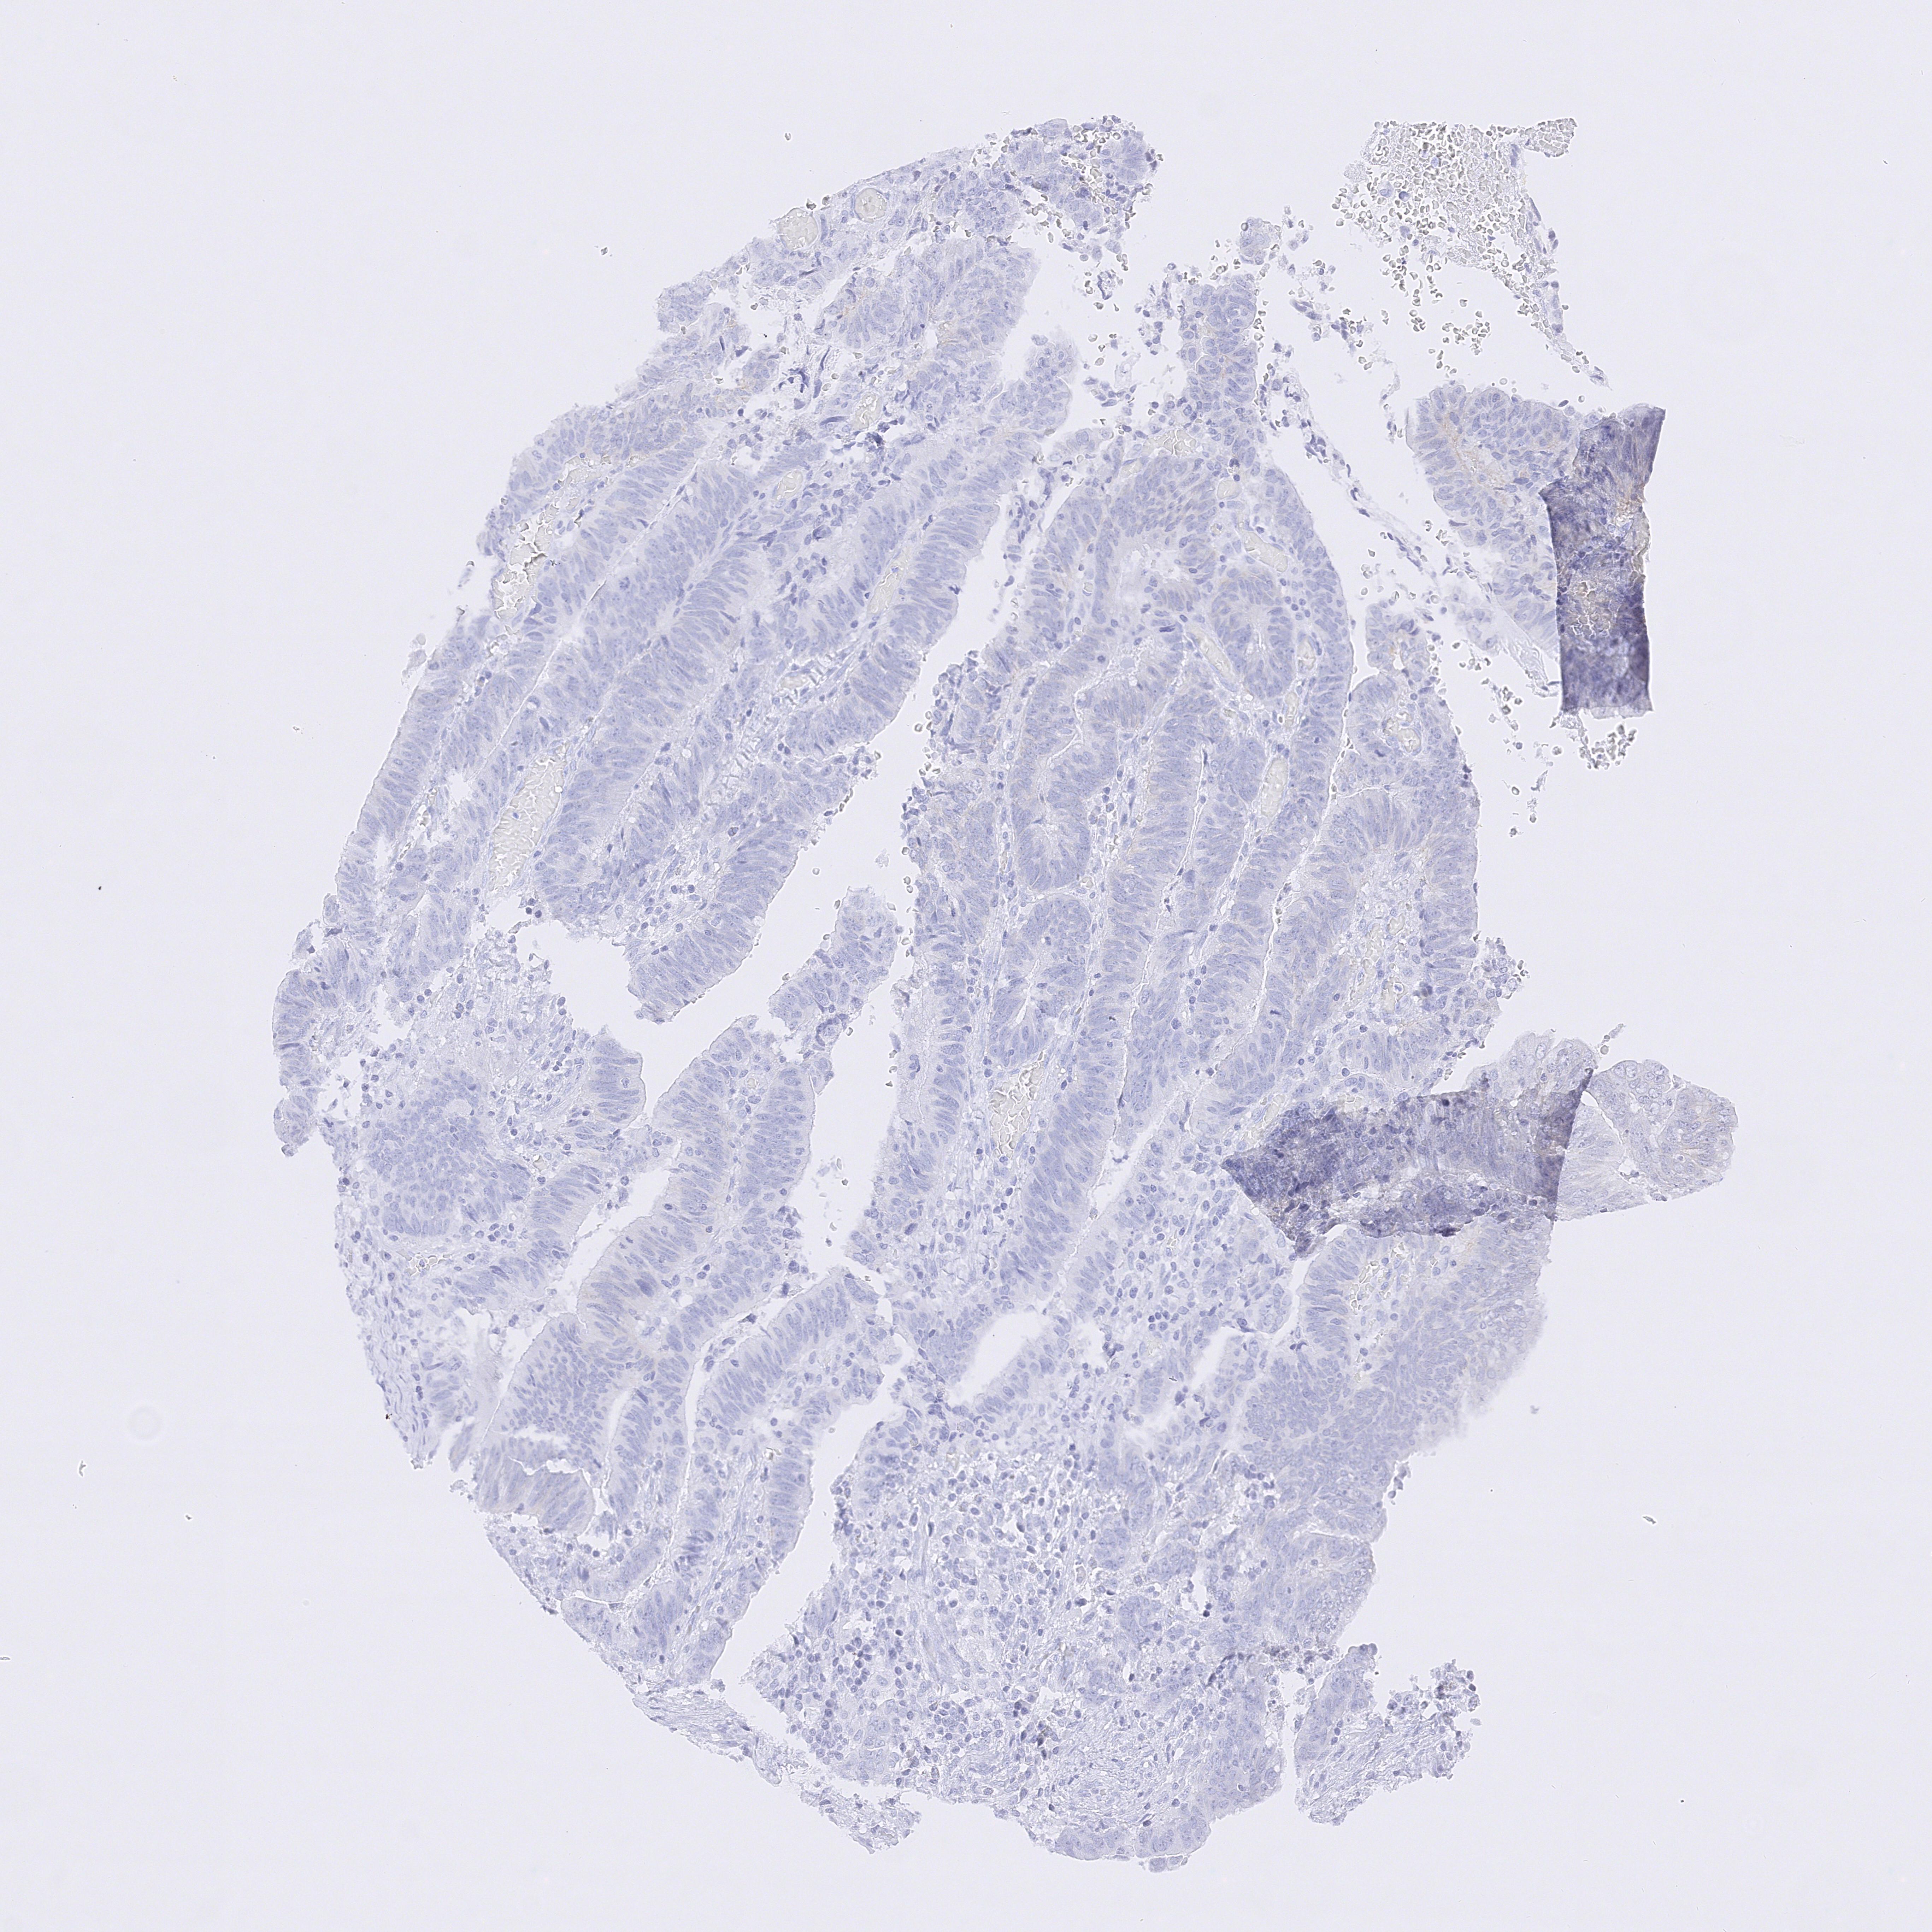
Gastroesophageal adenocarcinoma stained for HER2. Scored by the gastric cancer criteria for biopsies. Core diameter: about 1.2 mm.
{"her2_ihc_score": "0", "interpretation": "negative"}